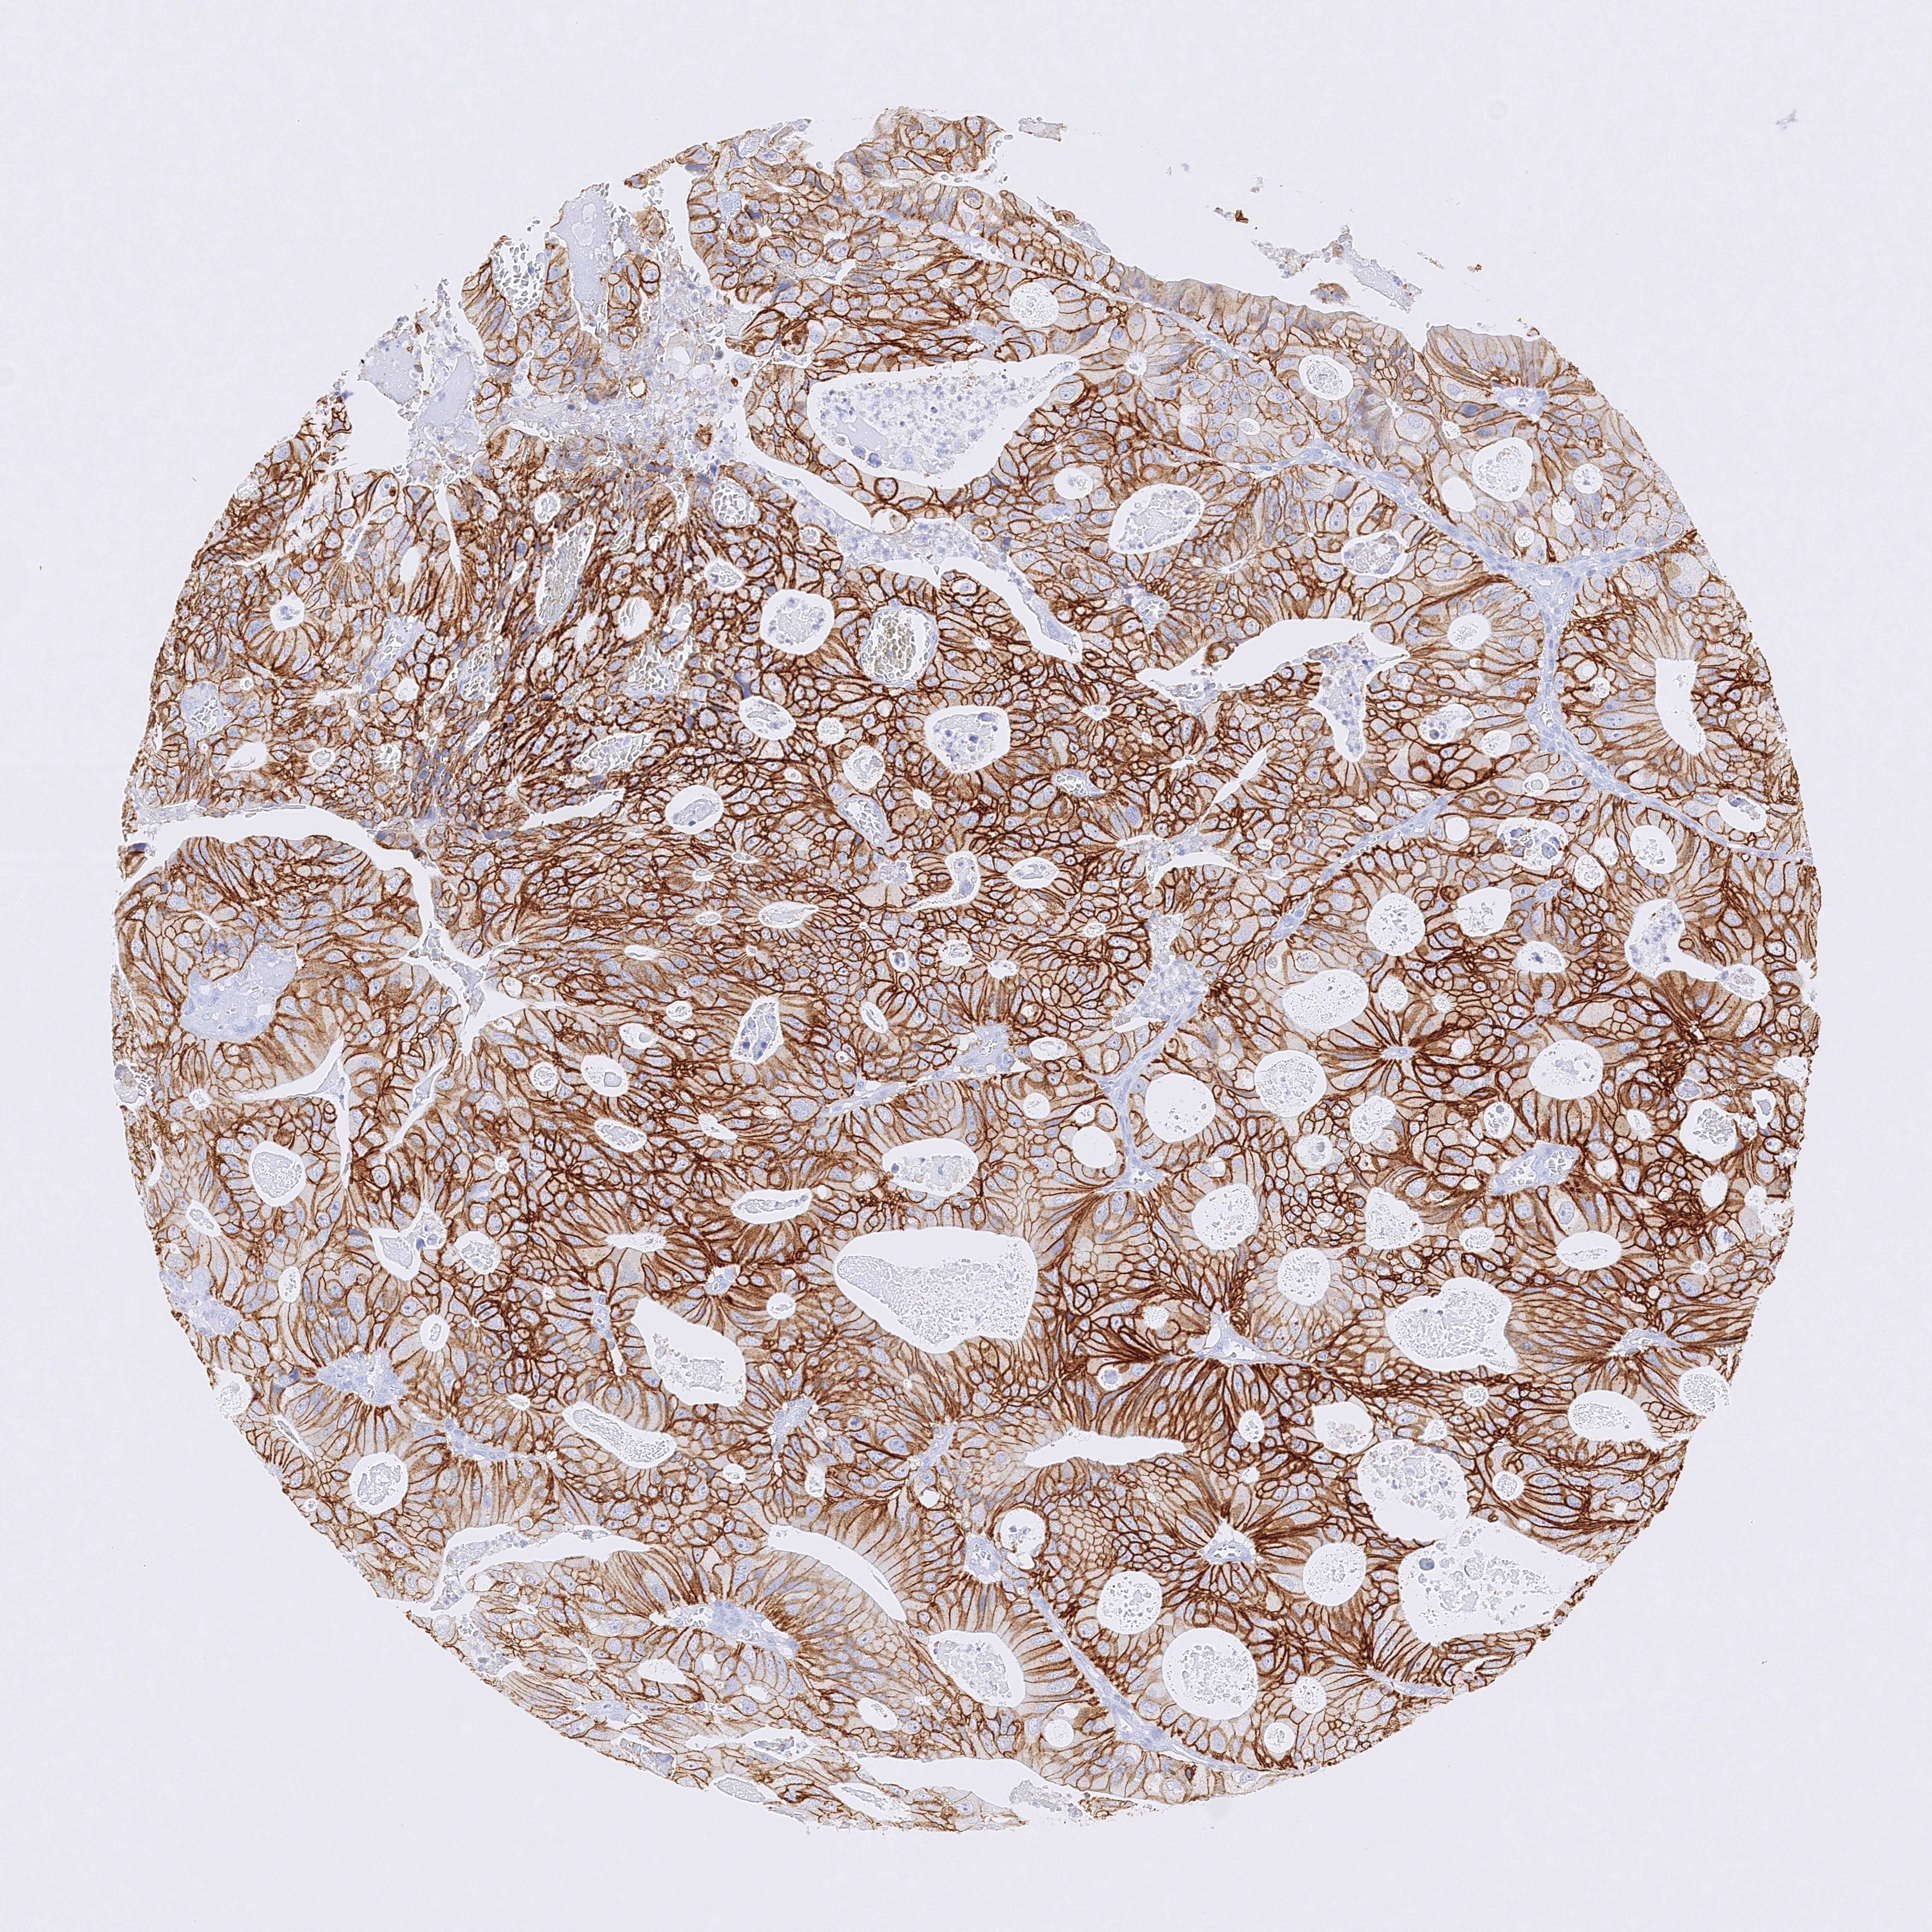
HER2 IHC on a tissue microarray spot of gastroesophageal adenocarcinoma.
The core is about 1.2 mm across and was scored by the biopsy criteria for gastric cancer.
HER2 score 3+, defined as a cluster of 5 or more tumor cells with strong membrane staining, complete, basolateral or lateral. The result is positive.